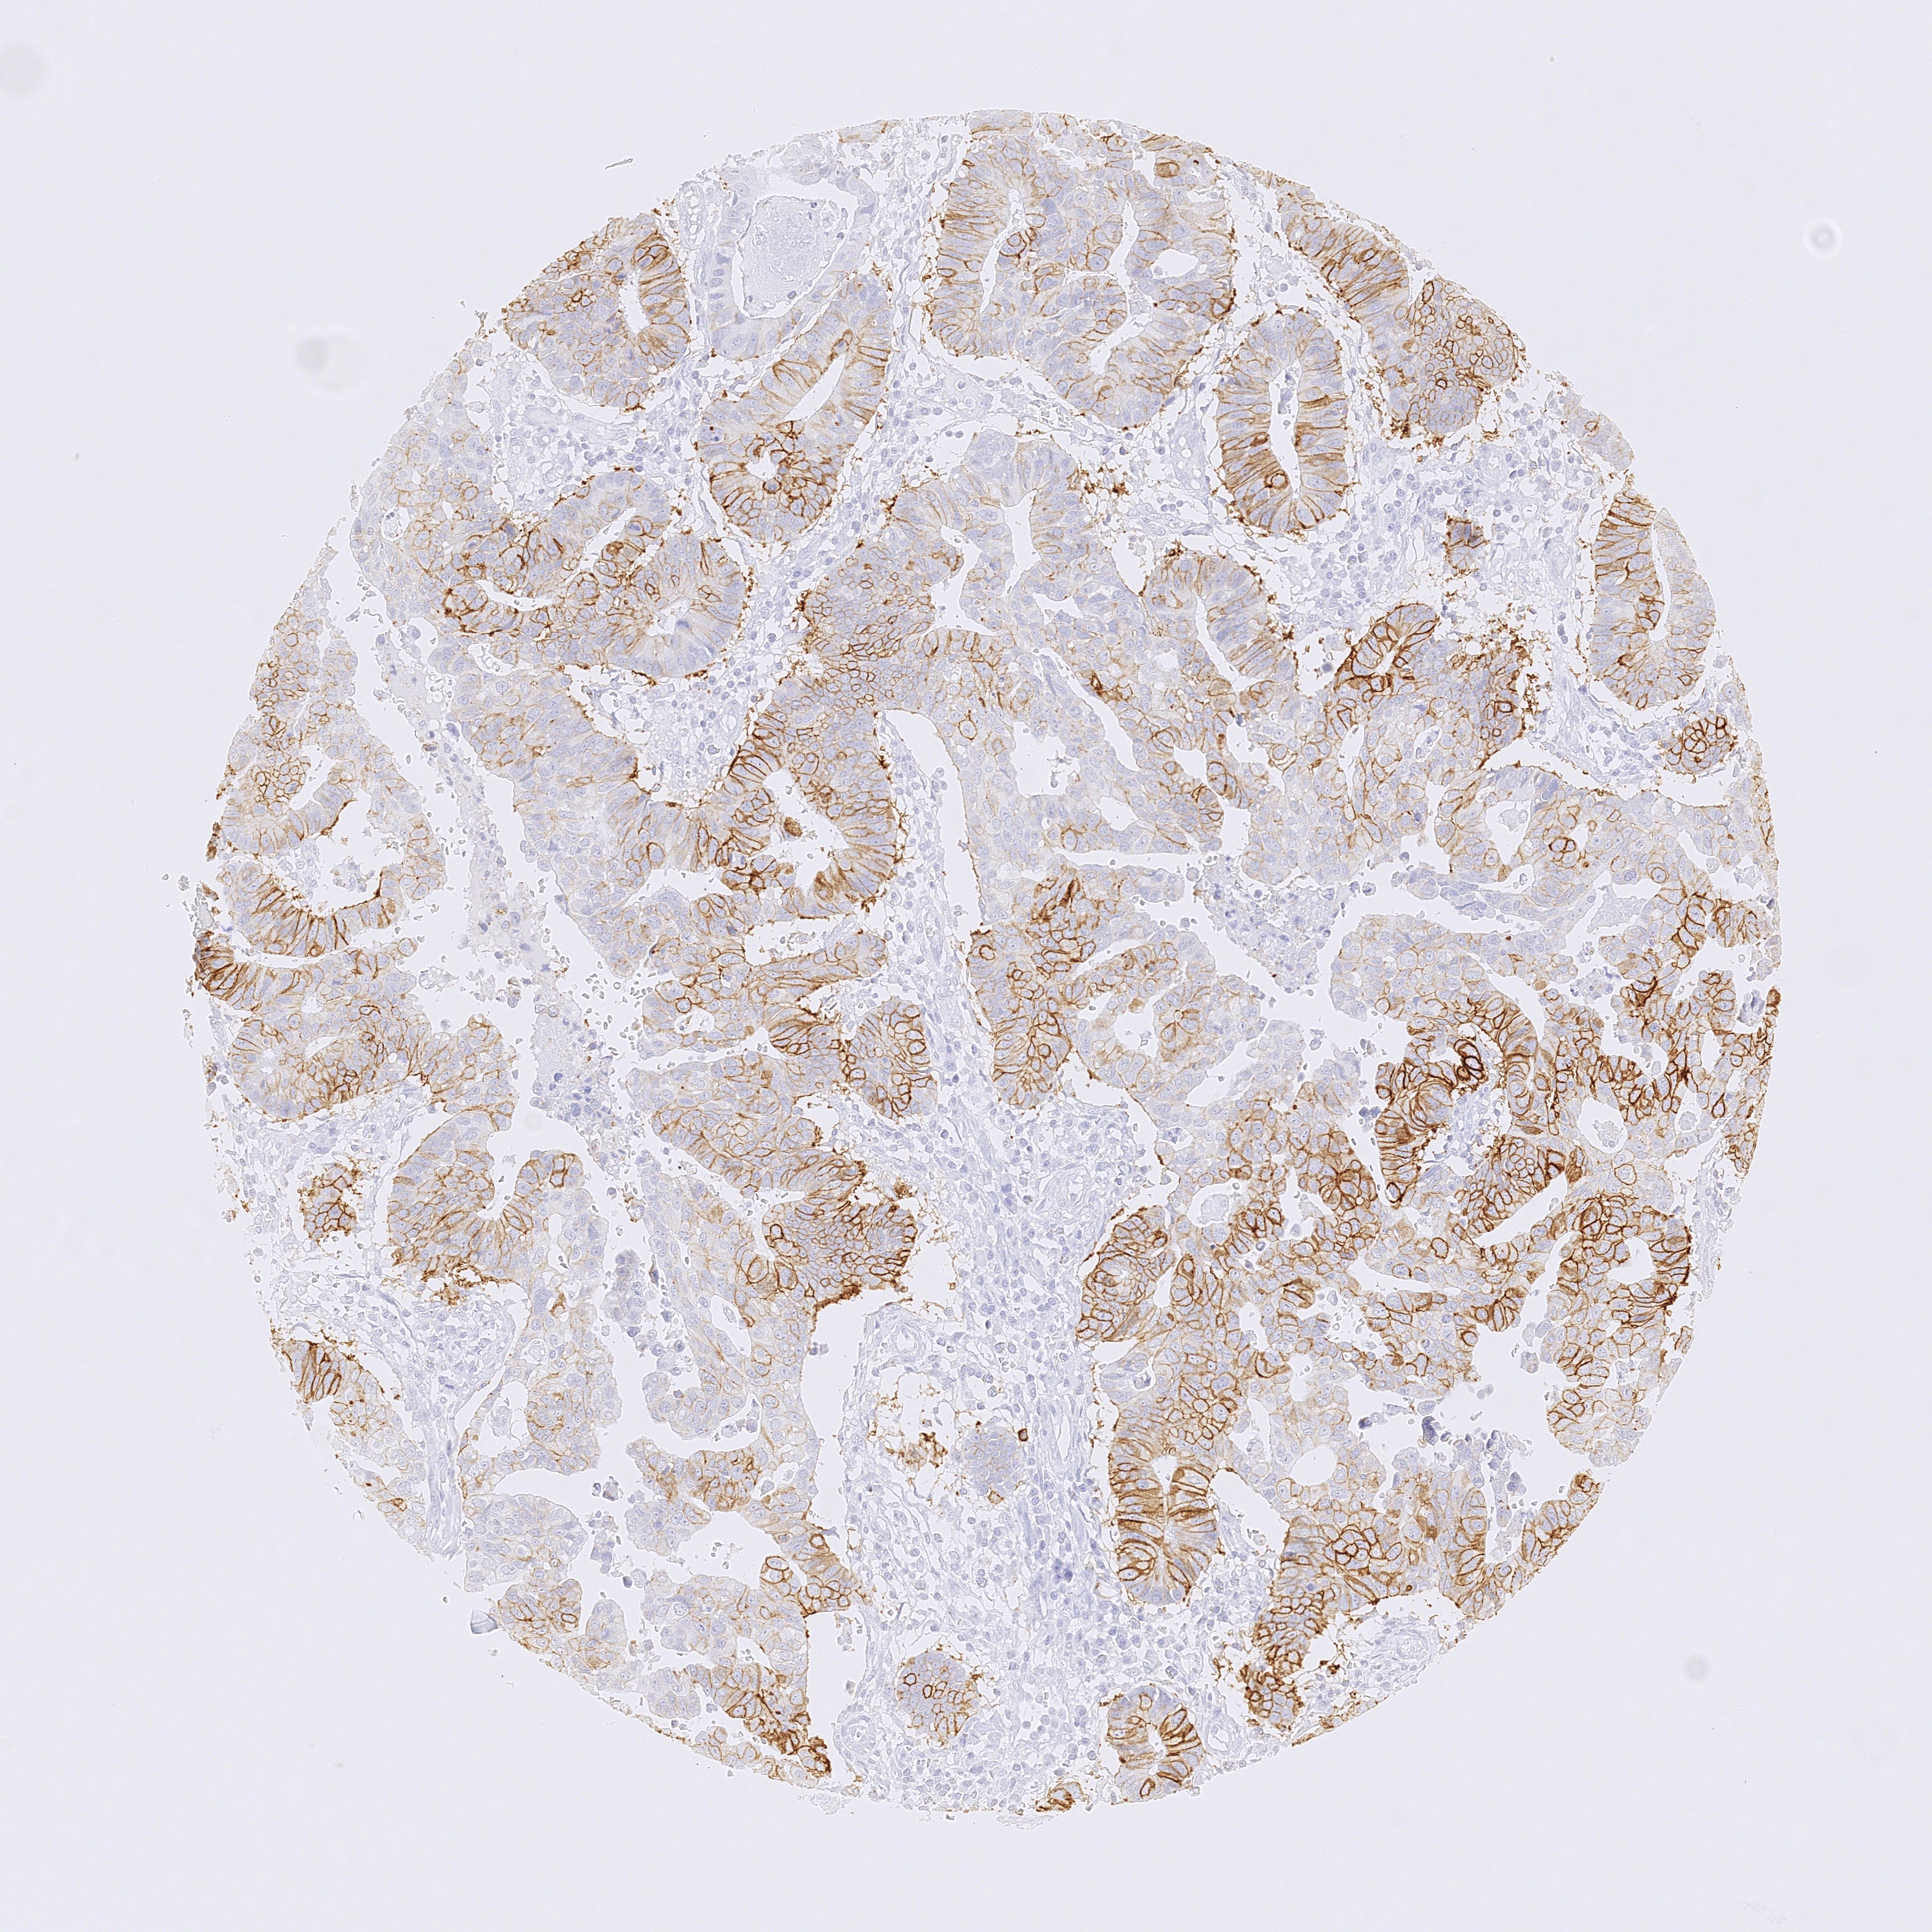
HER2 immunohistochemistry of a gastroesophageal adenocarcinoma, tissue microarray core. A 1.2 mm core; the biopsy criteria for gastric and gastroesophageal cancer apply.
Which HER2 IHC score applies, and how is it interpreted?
IHC score: 3+ (positive).